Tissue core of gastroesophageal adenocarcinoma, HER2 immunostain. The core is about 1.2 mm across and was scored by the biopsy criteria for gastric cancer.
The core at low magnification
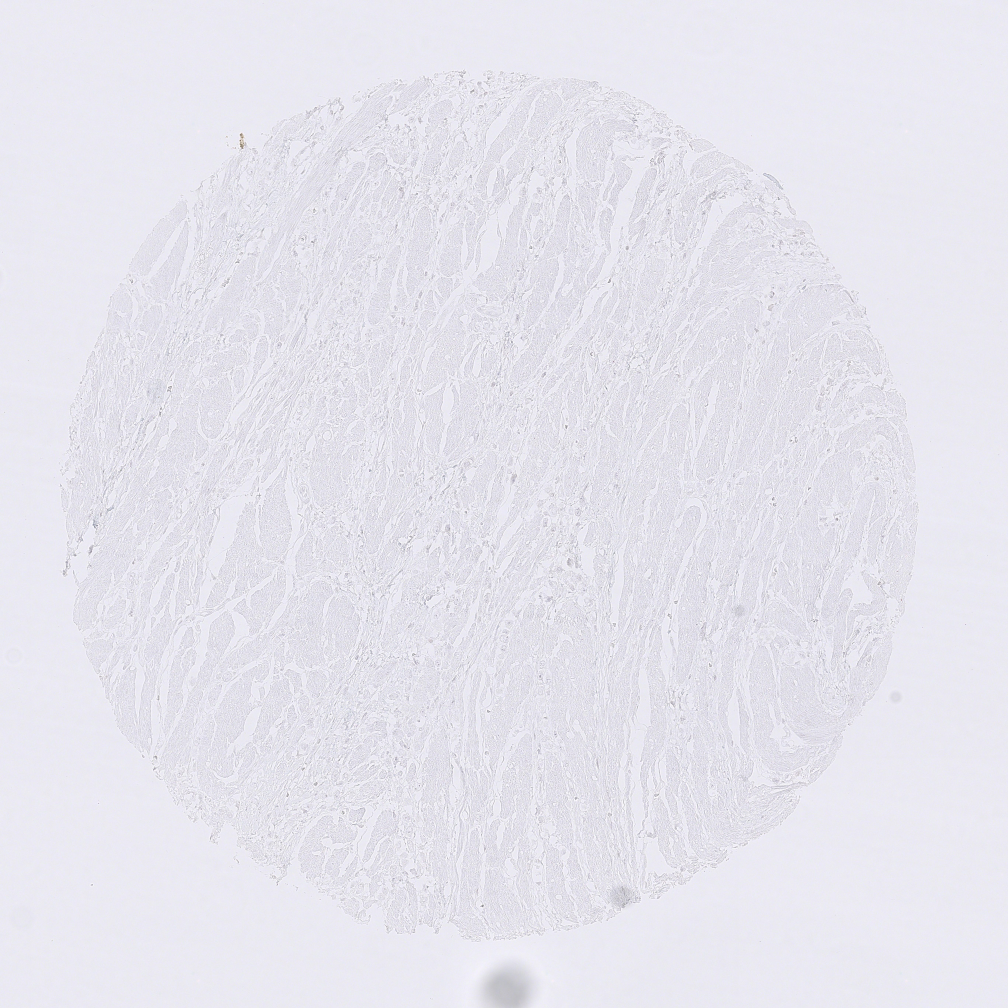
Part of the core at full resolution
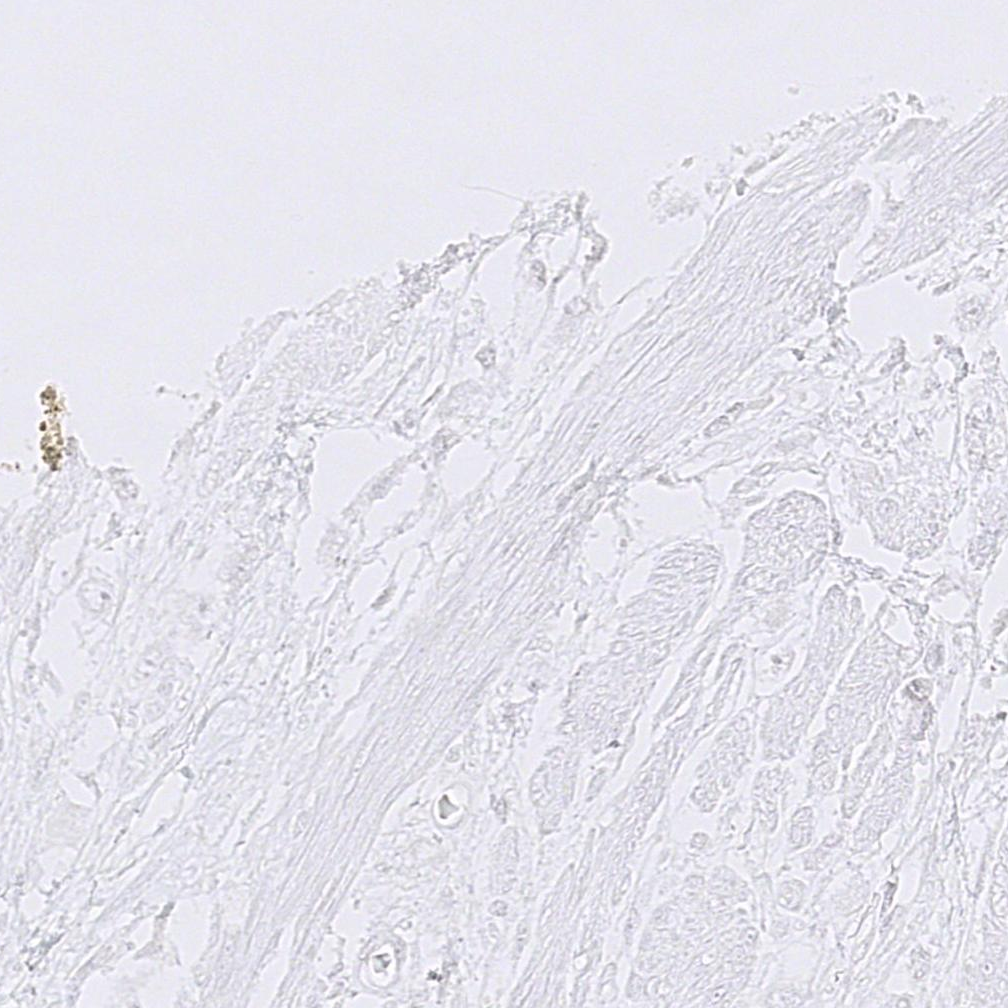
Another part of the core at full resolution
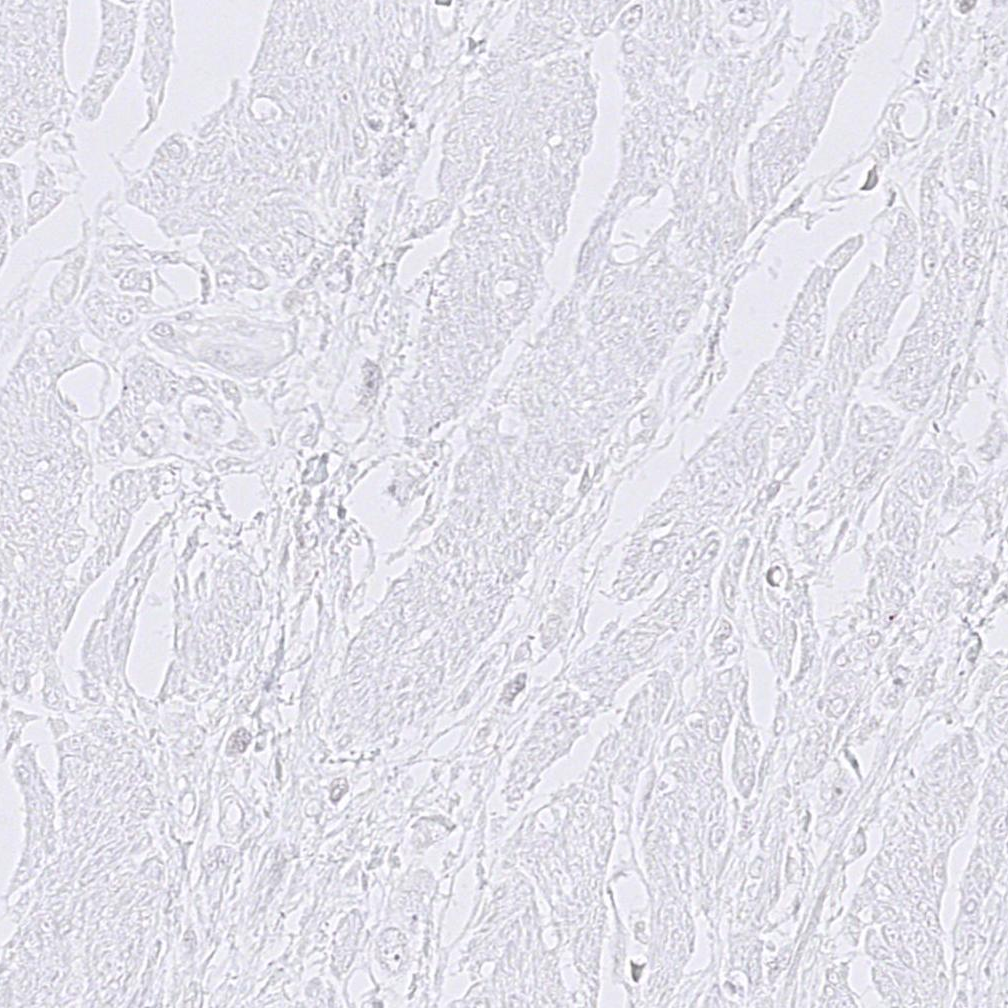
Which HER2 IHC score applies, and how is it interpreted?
HER2 IHC score: 0 (negative).